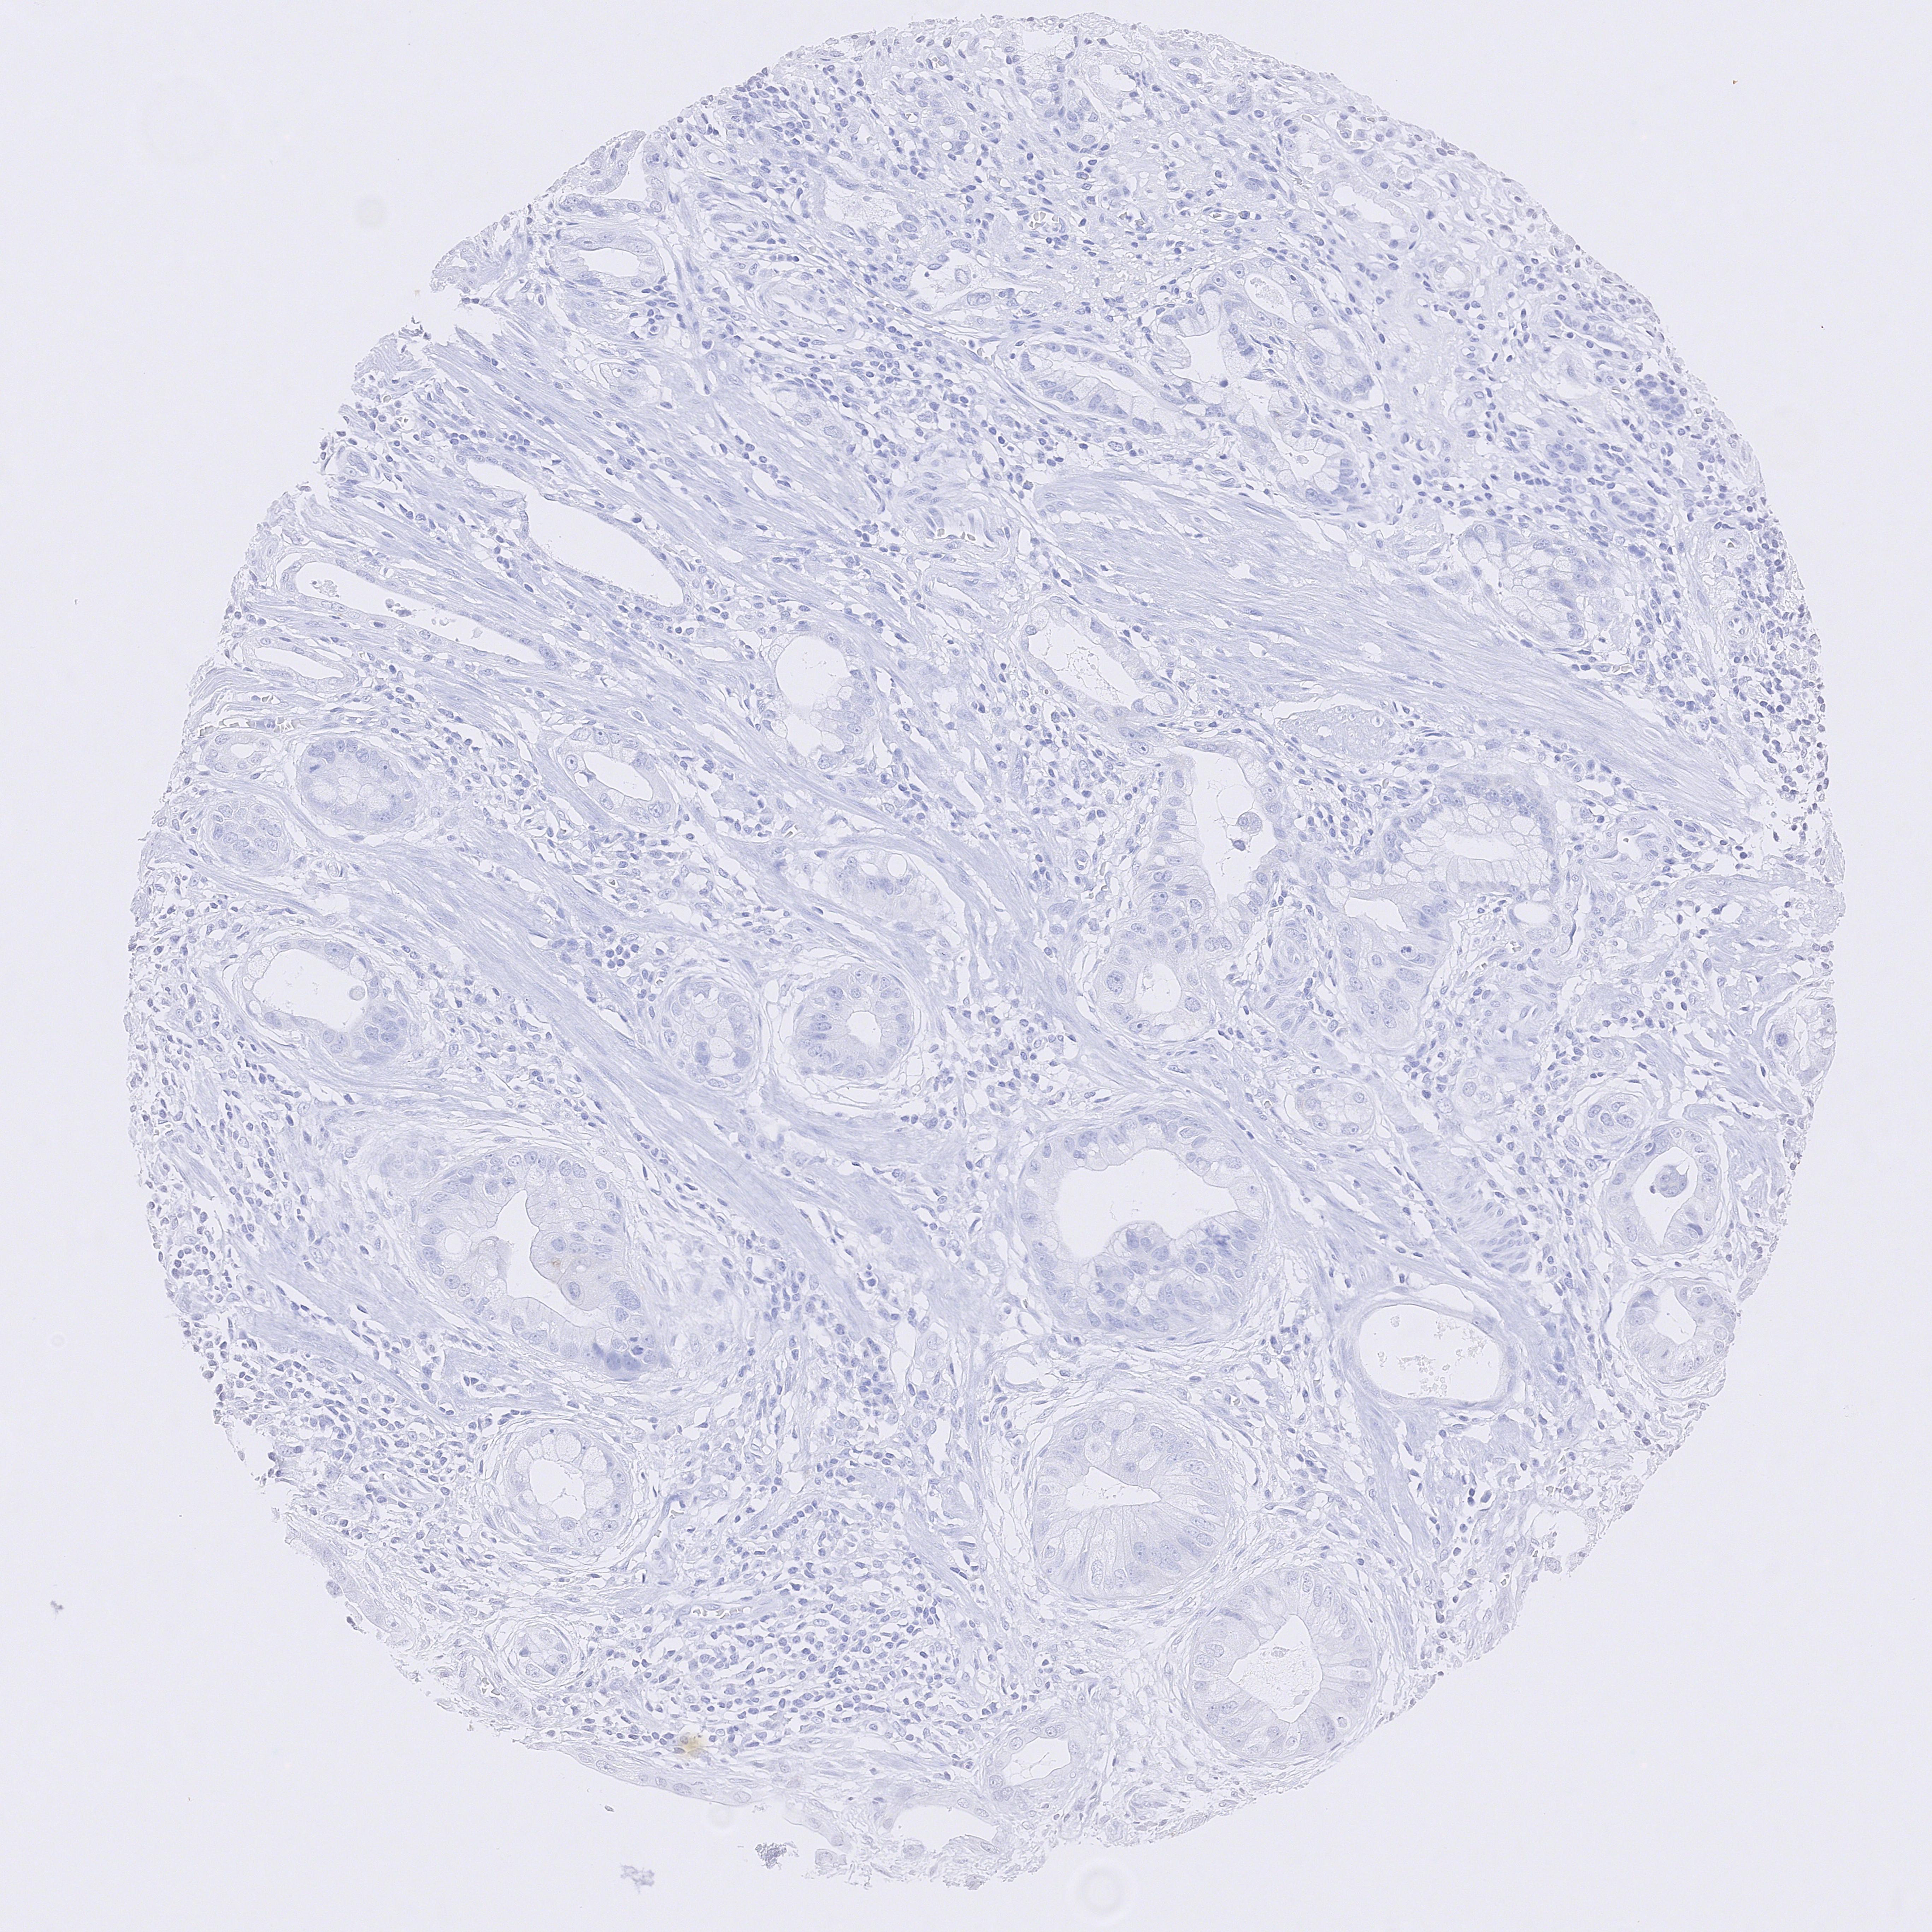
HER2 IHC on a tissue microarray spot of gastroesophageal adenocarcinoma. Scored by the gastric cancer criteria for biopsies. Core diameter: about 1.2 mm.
HER2 score: 0, negative. This score means no group of 5 or more tumor cells with membrane staining.